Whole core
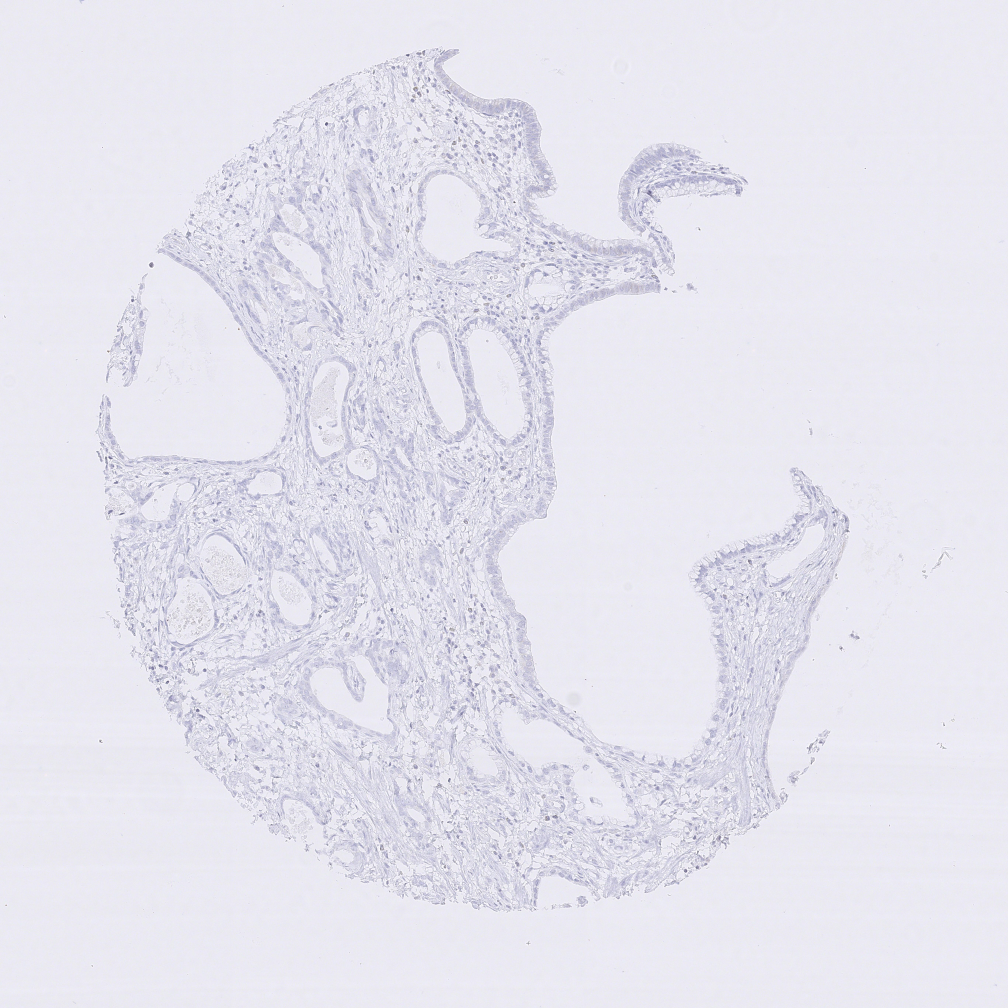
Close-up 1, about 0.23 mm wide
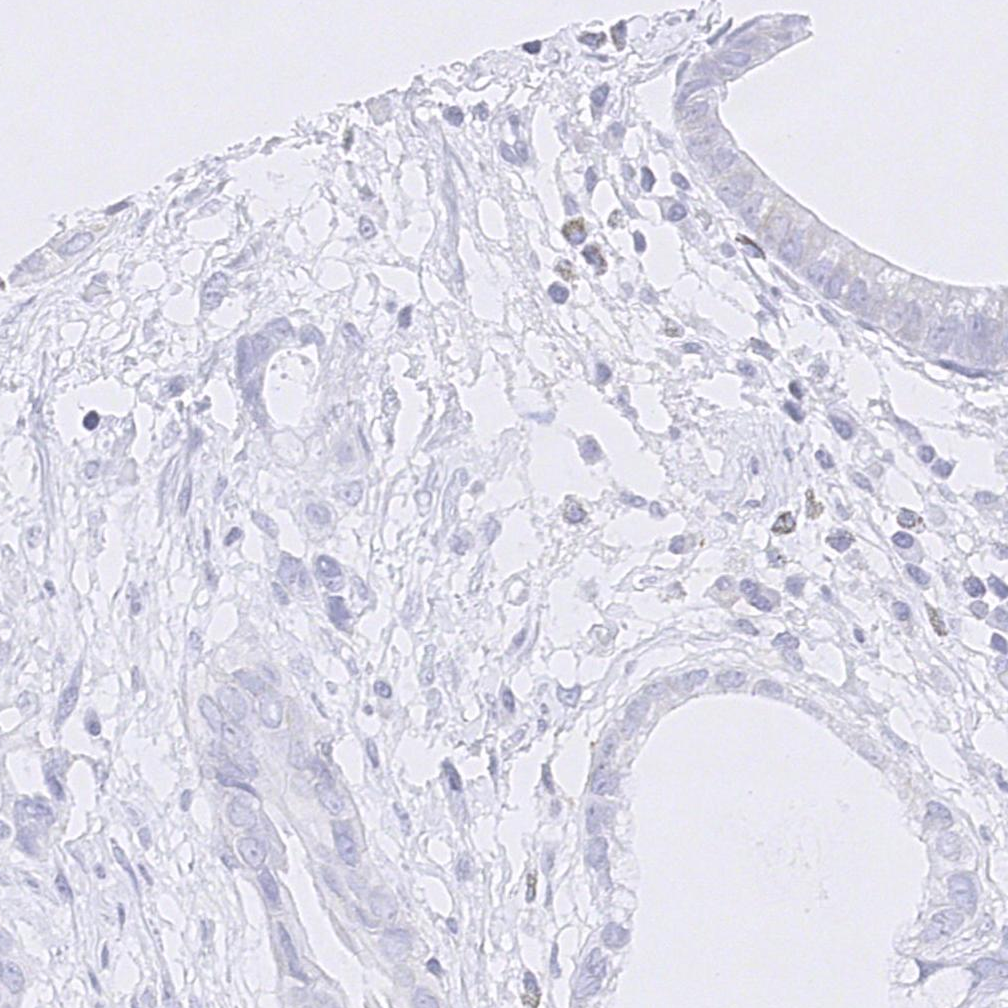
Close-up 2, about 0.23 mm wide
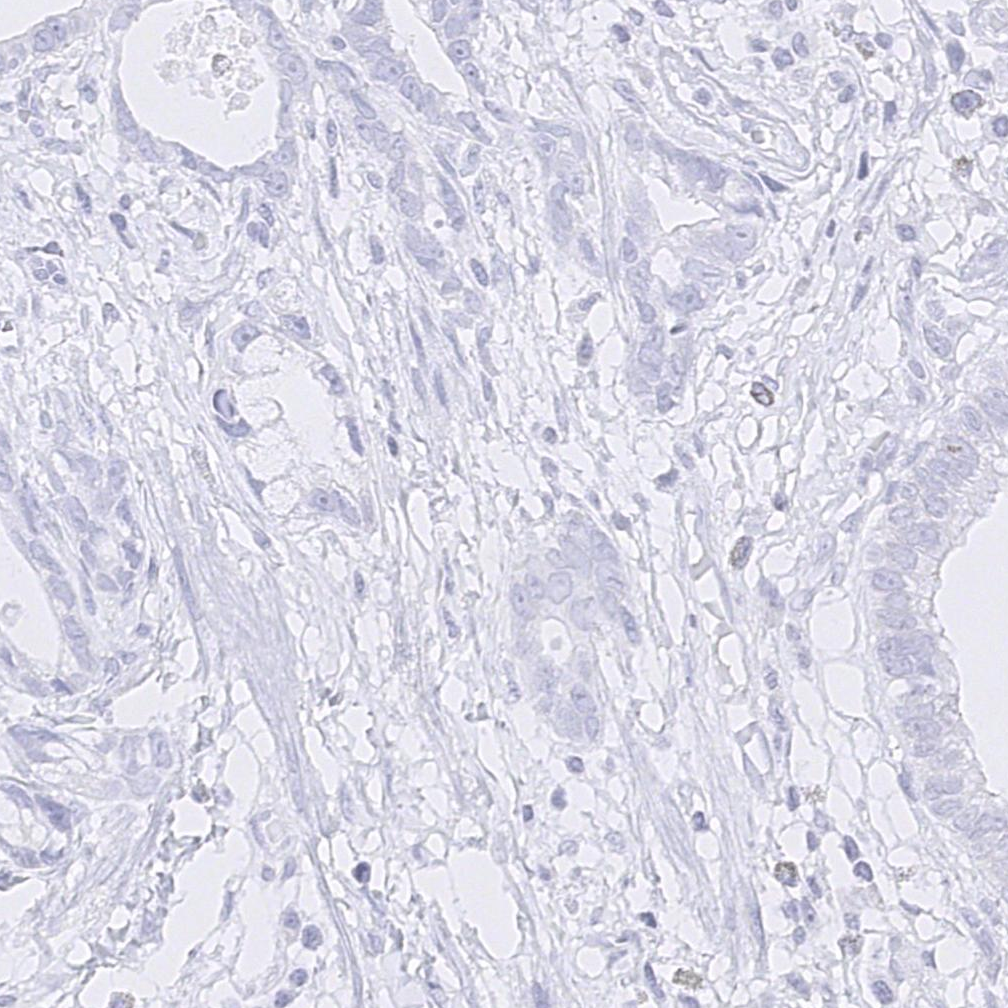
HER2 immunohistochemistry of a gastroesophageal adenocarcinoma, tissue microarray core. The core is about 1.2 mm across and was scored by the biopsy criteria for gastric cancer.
{"her2_score": "0", "interpretation": "negative"}